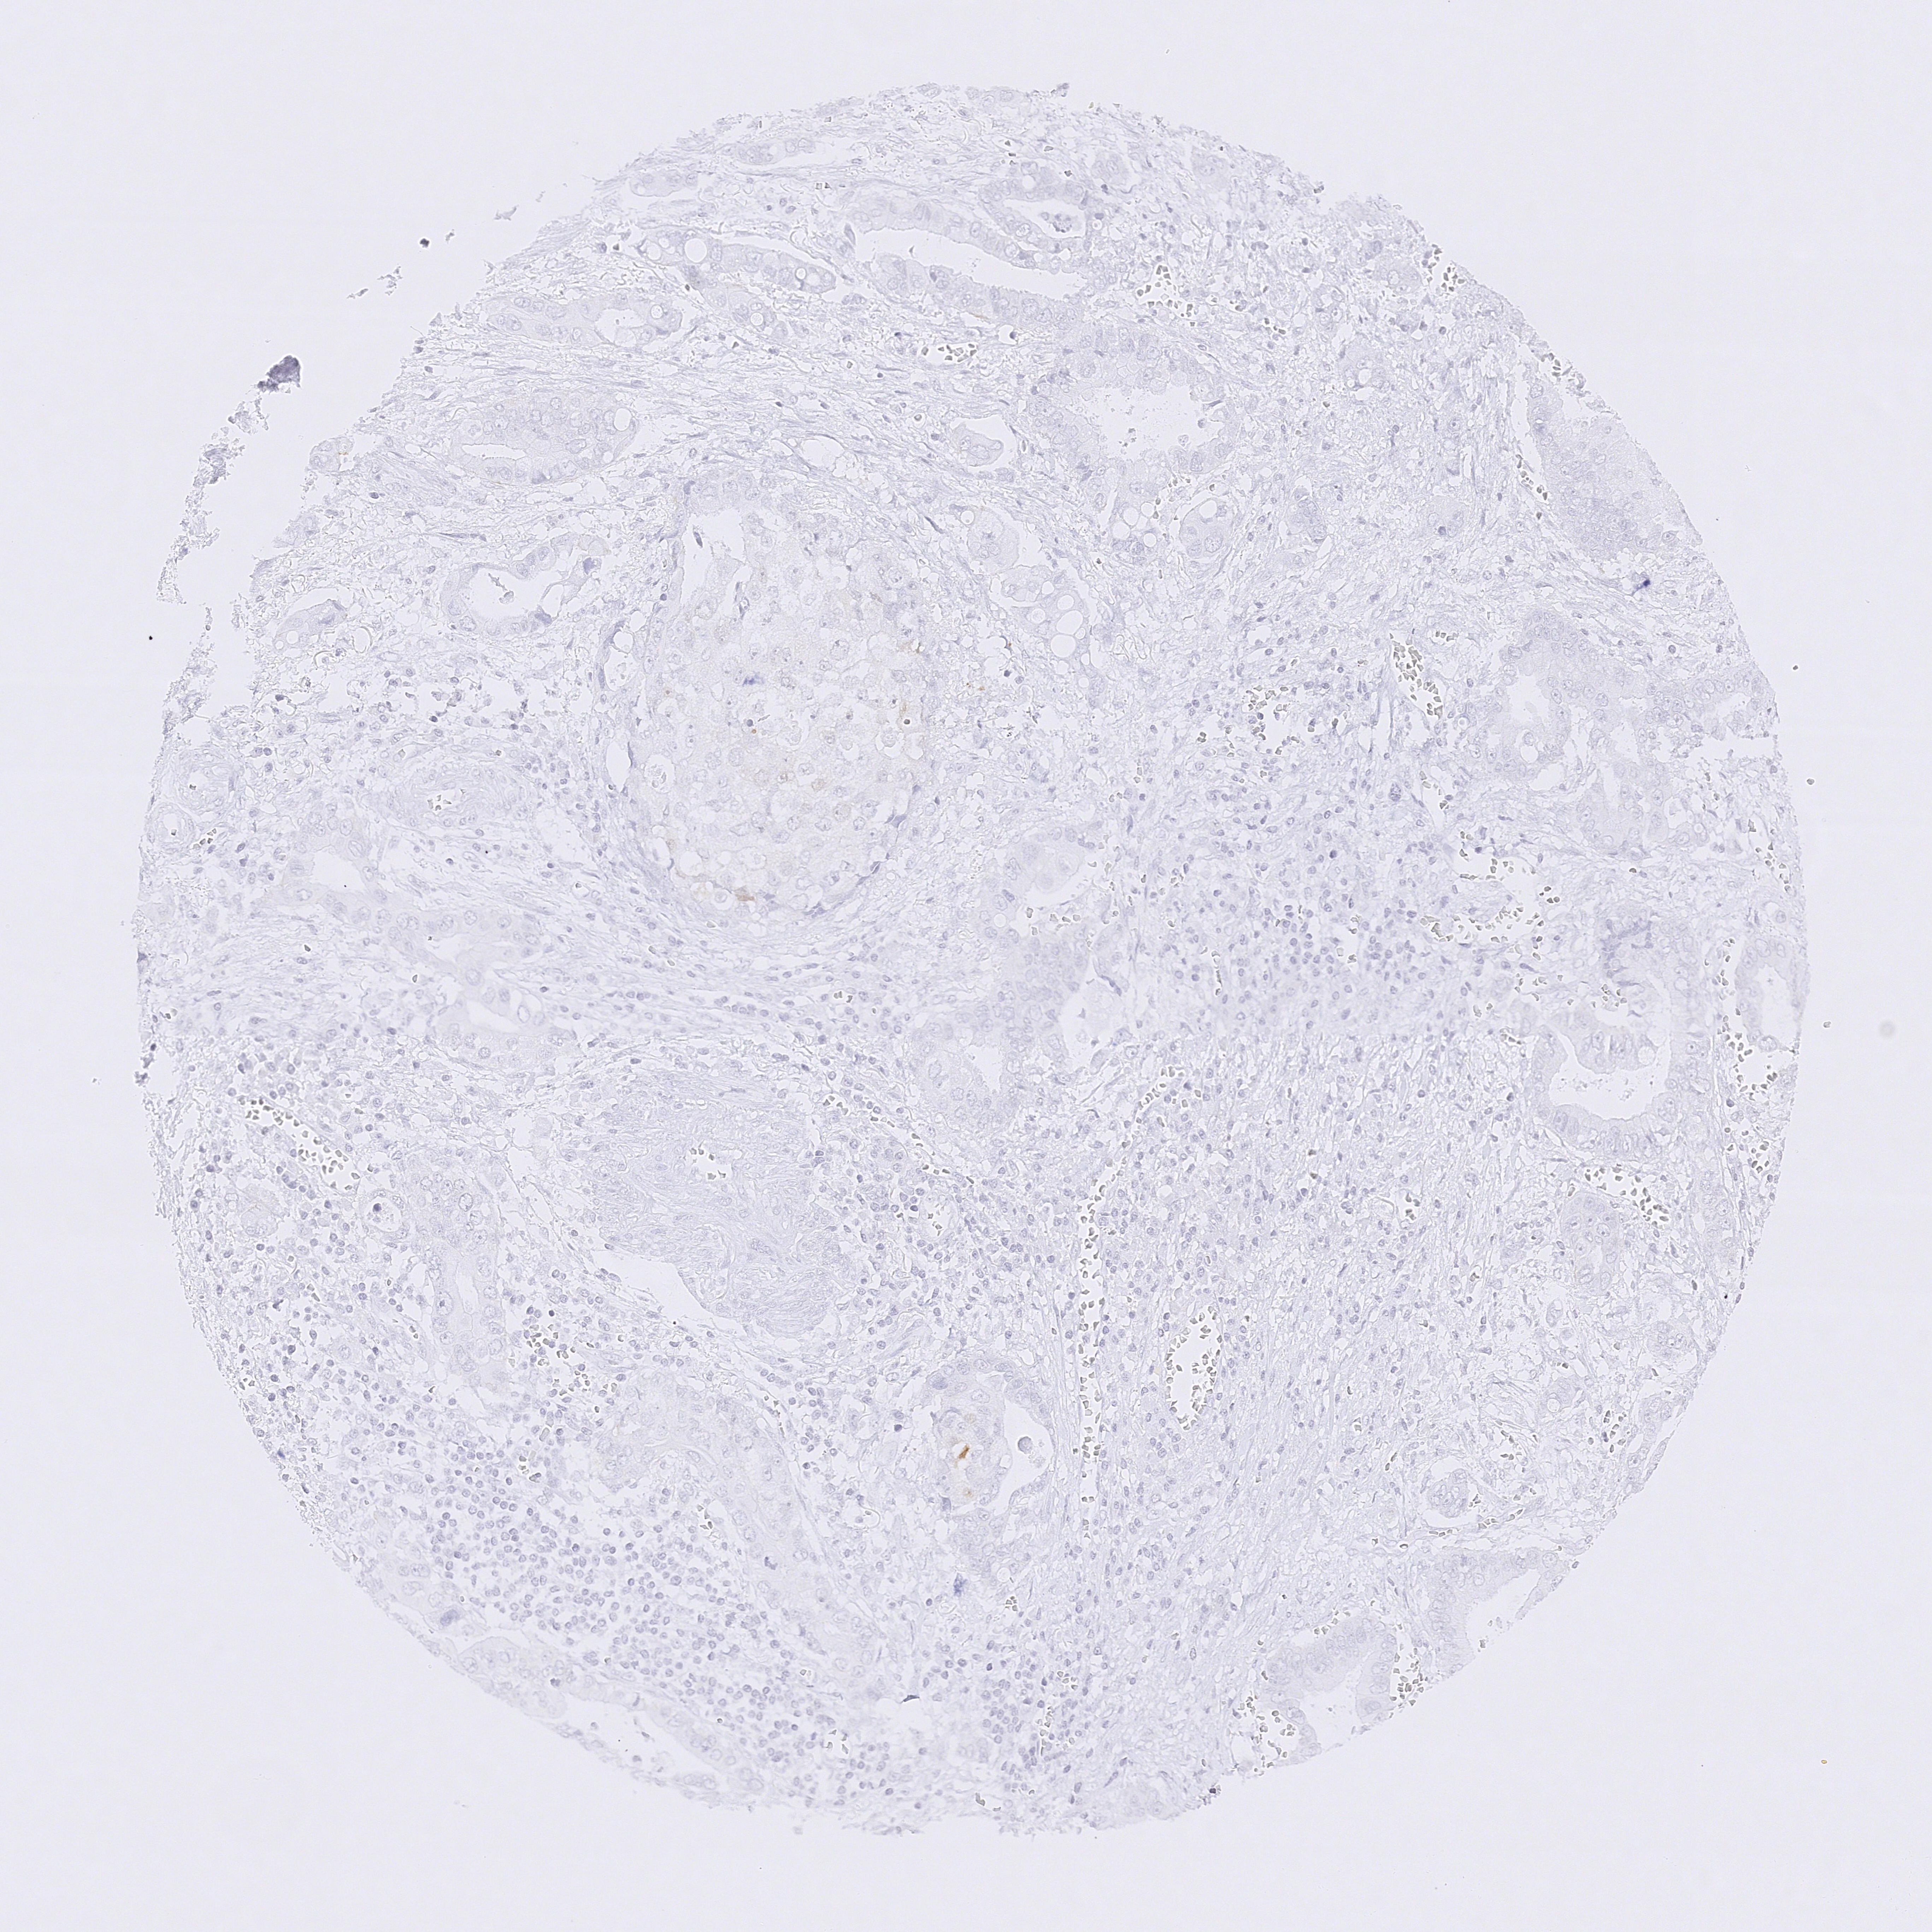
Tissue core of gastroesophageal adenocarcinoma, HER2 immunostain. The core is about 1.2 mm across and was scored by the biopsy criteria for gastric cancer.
IHC score: 0
Interpretation: negative